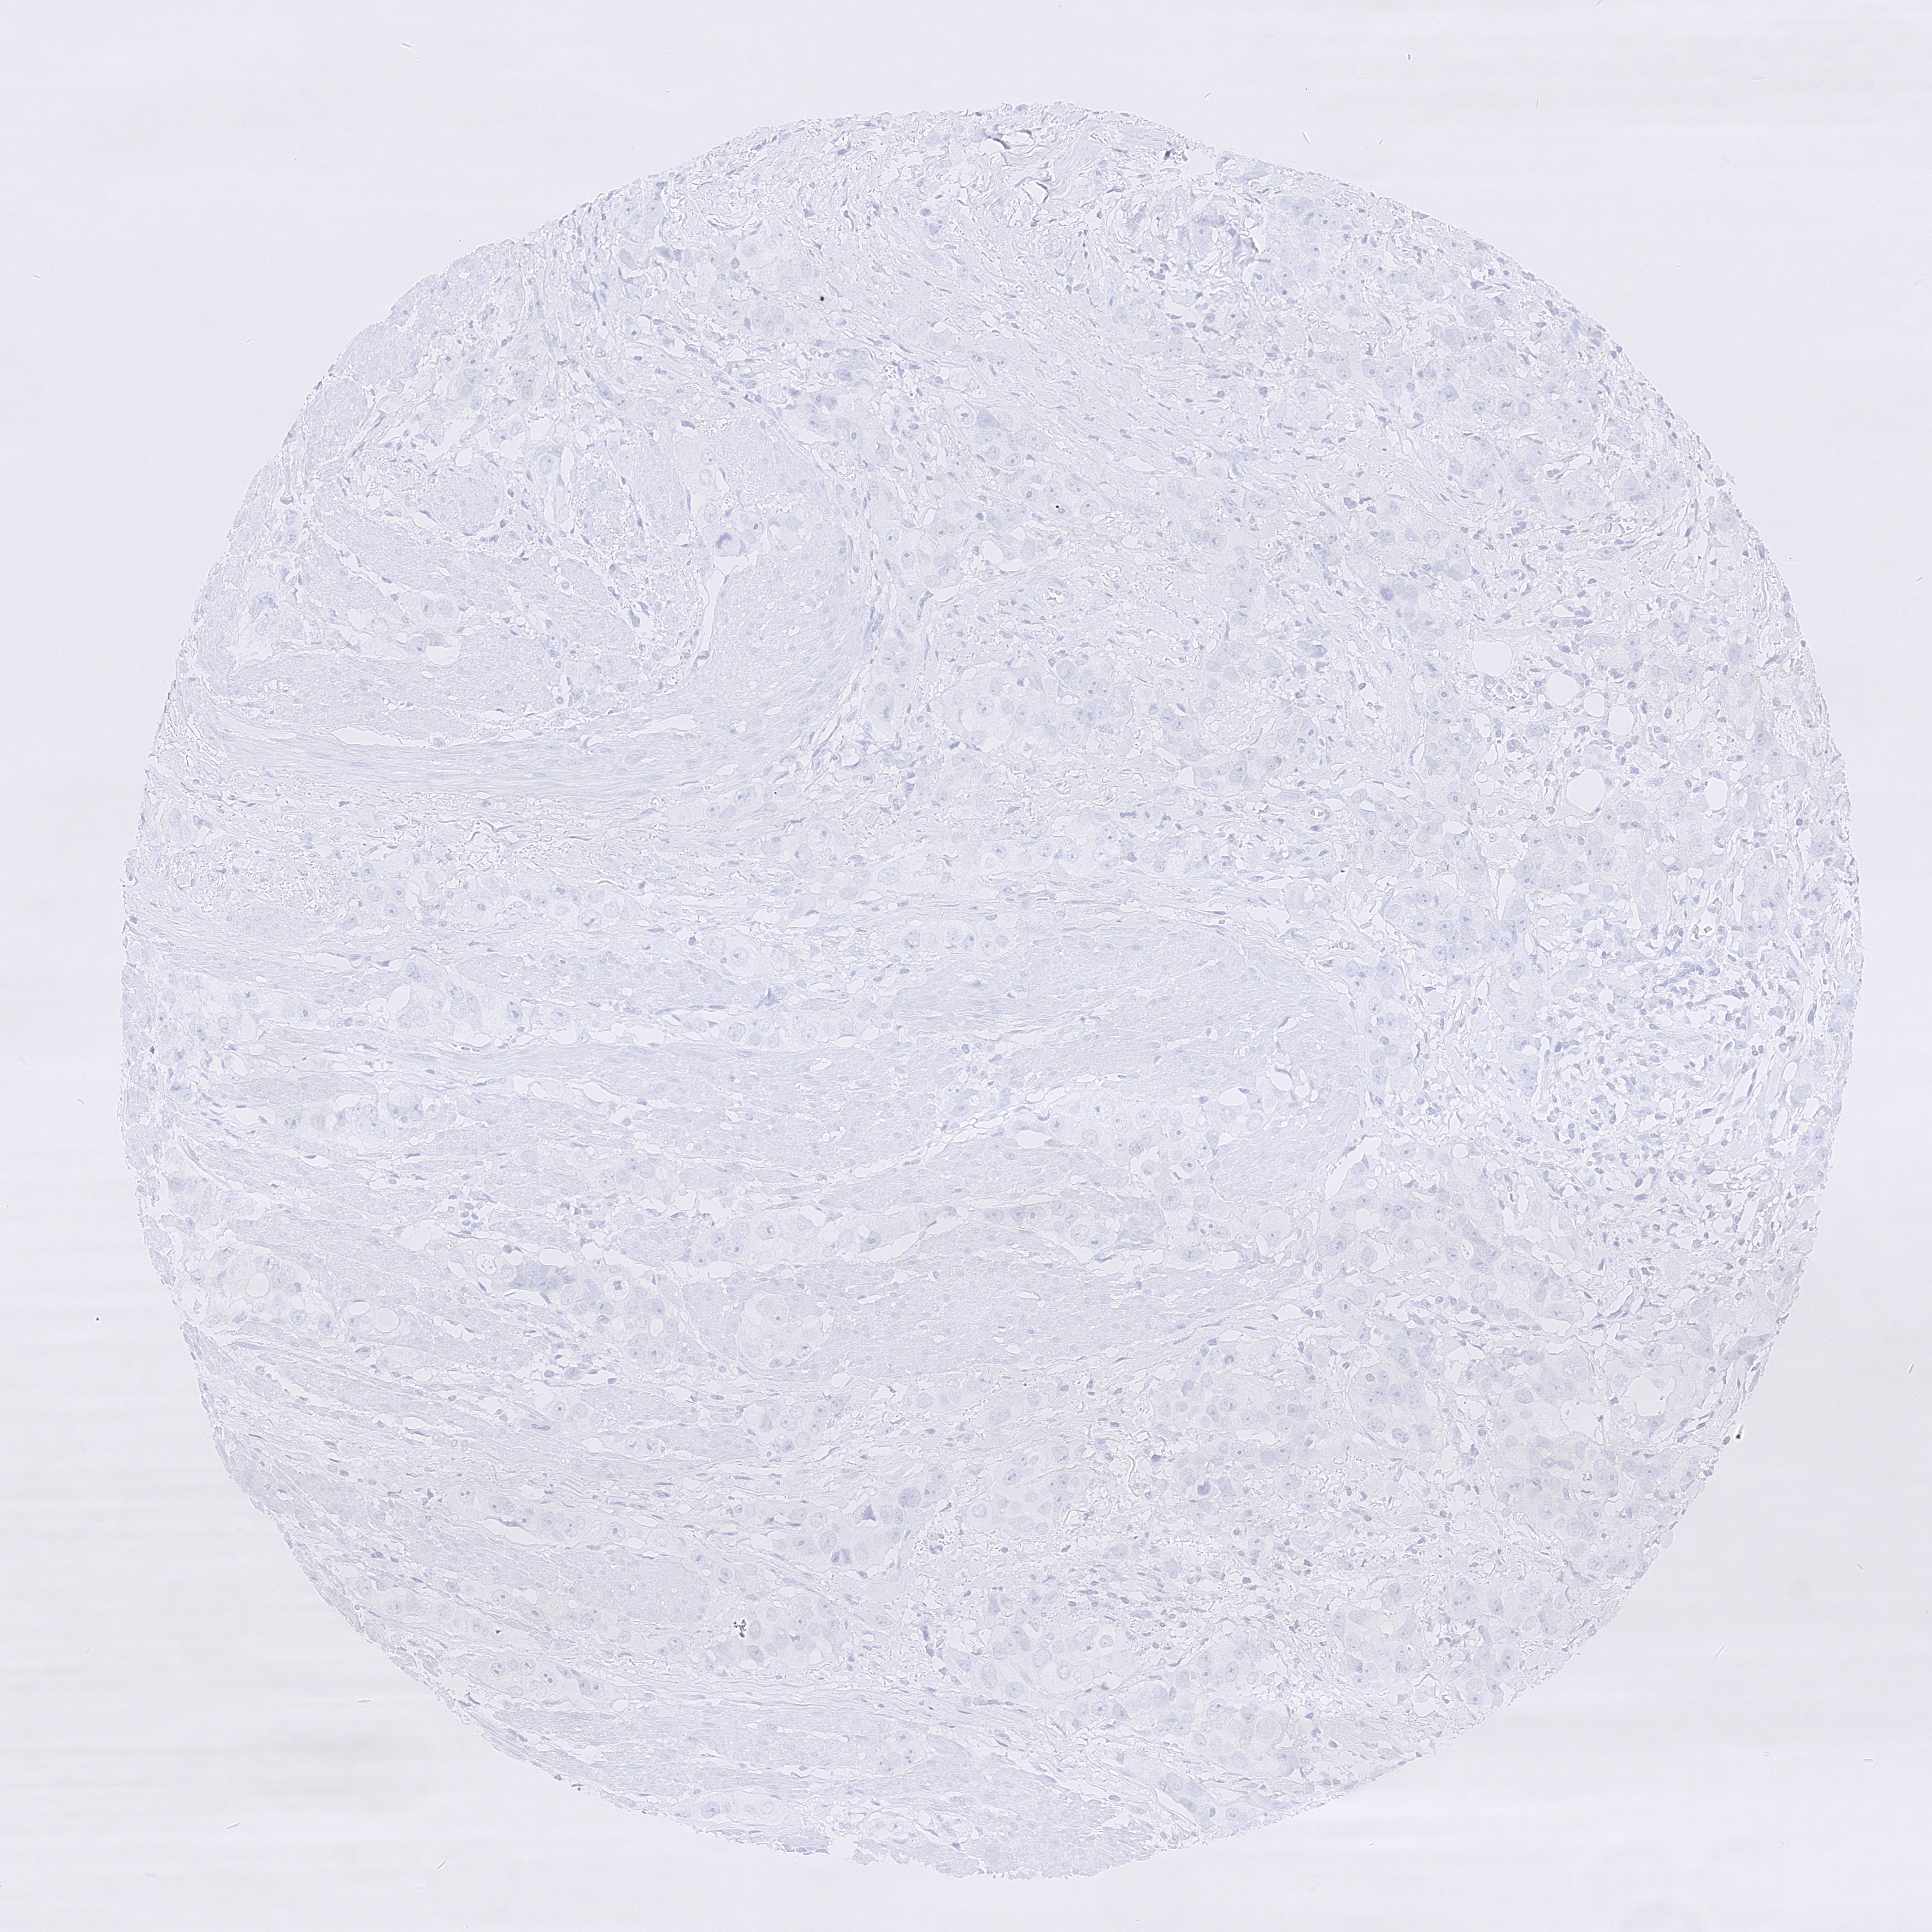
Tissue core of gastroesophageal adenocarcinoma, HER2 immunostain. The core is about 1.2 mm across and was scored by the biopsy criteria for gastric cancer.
Score 0, which is negative.